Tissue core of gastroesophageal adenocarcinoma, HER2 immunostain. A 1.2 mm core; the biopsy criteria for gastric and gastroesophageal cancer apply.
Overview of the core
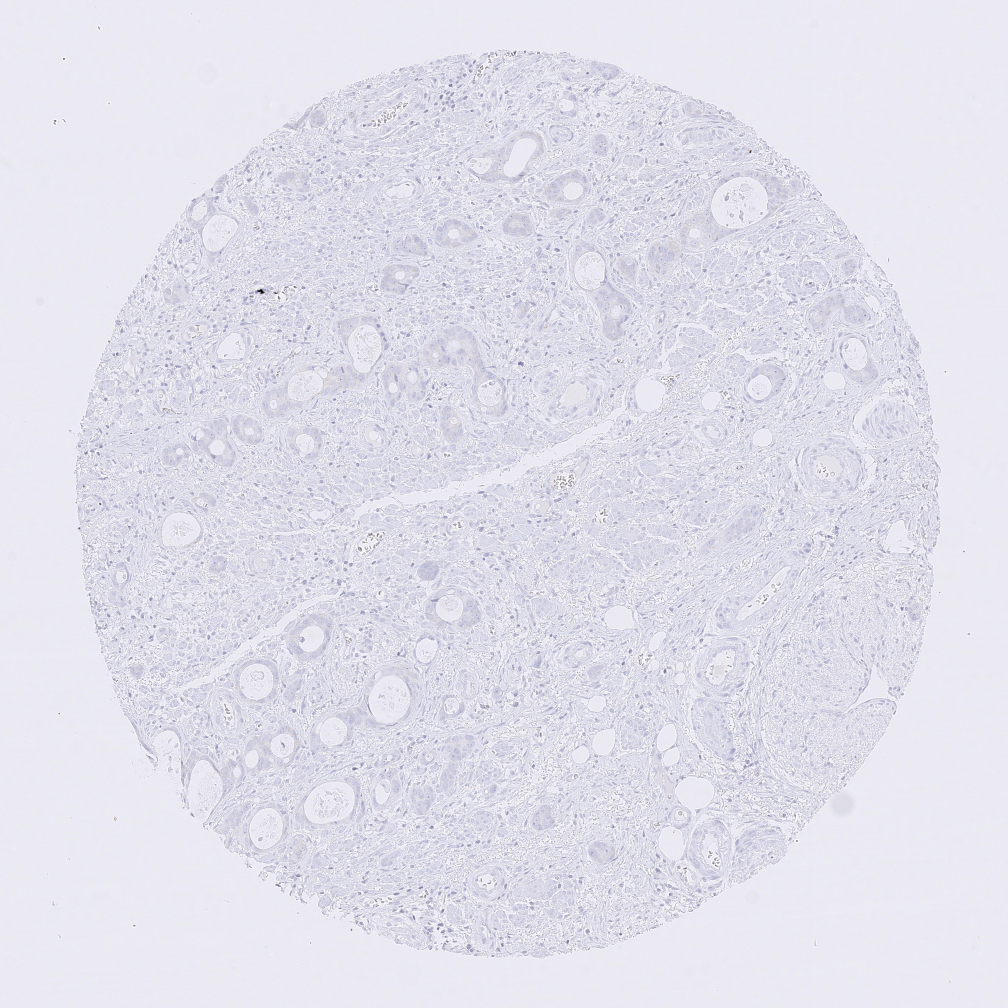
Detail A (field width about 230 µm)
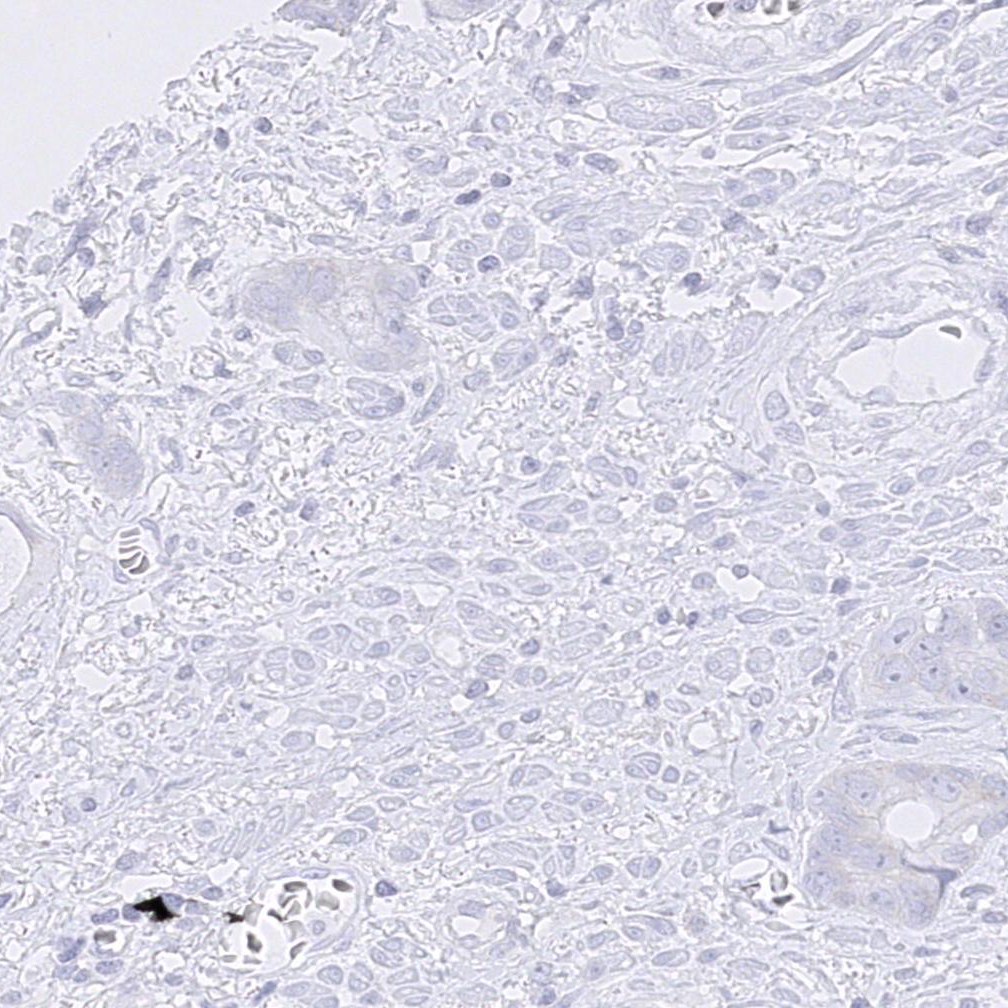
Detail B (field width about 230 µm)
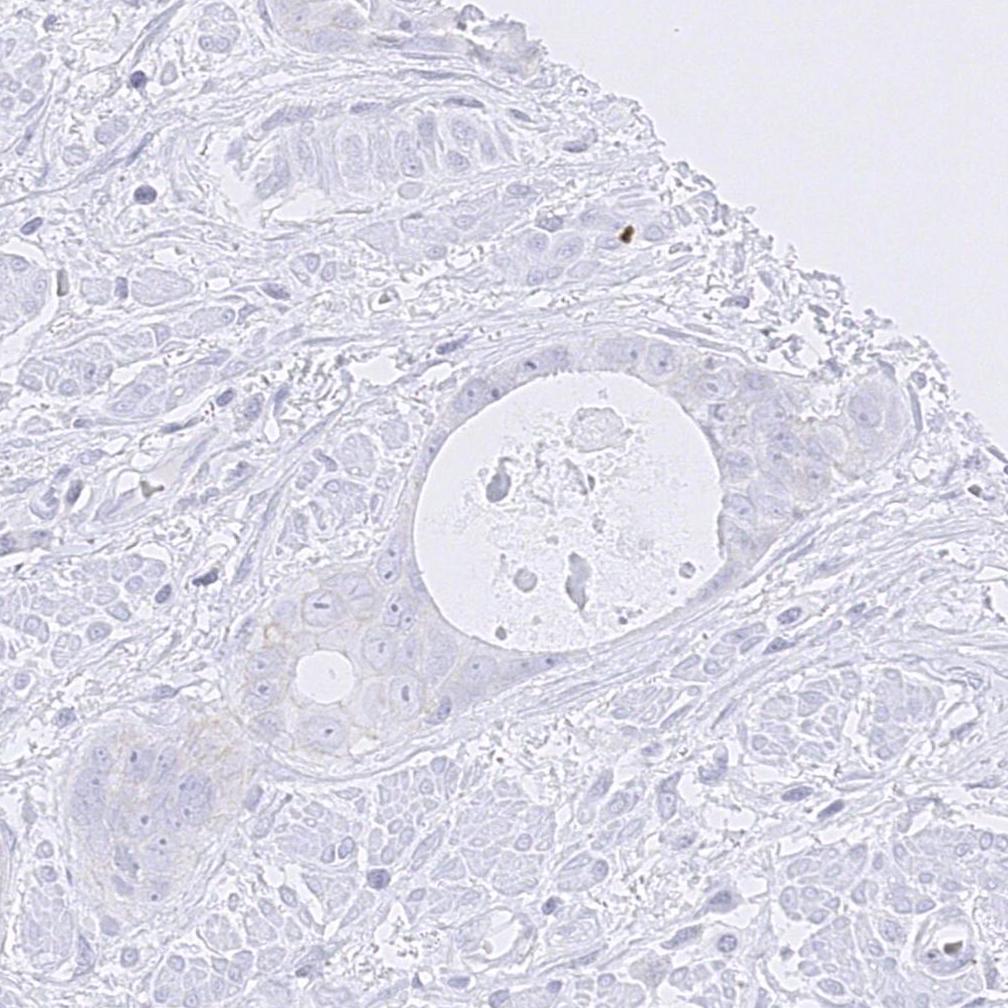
HER2 score 0, negative.